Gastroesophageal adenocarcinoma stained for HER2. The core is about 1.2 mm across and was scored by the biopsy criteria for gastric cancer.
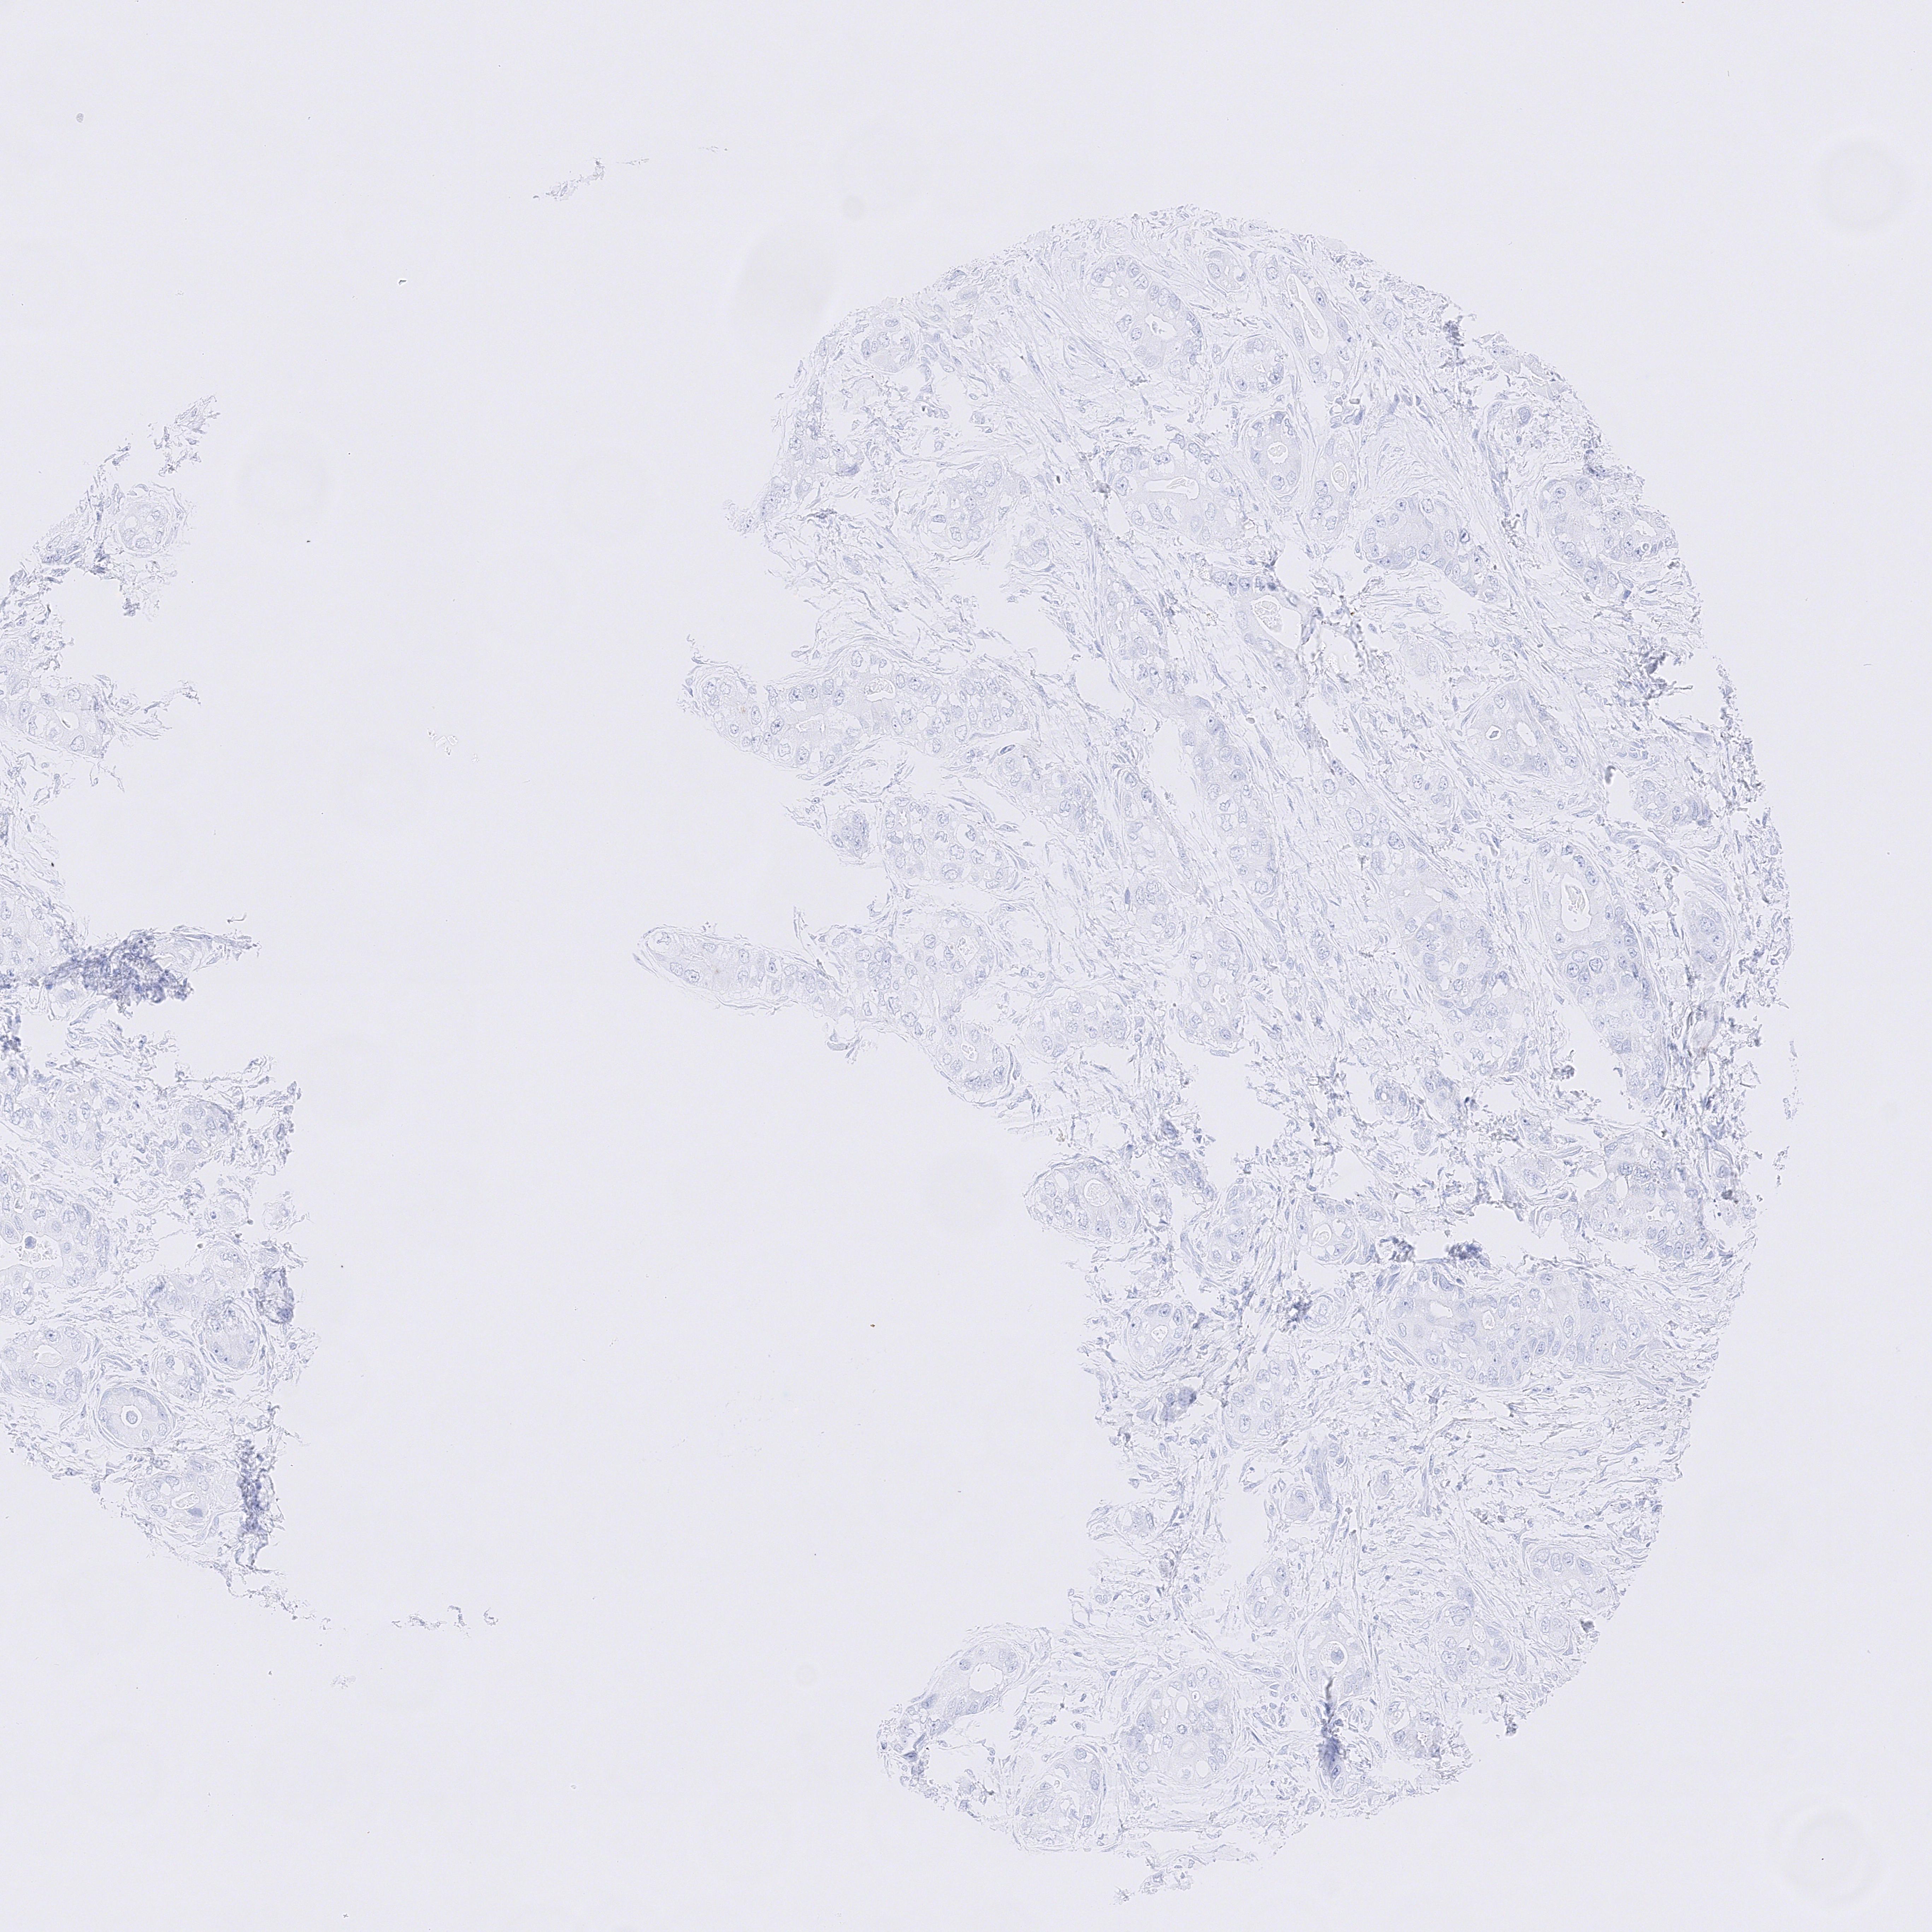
IHC score: 0
Interpretation: negative